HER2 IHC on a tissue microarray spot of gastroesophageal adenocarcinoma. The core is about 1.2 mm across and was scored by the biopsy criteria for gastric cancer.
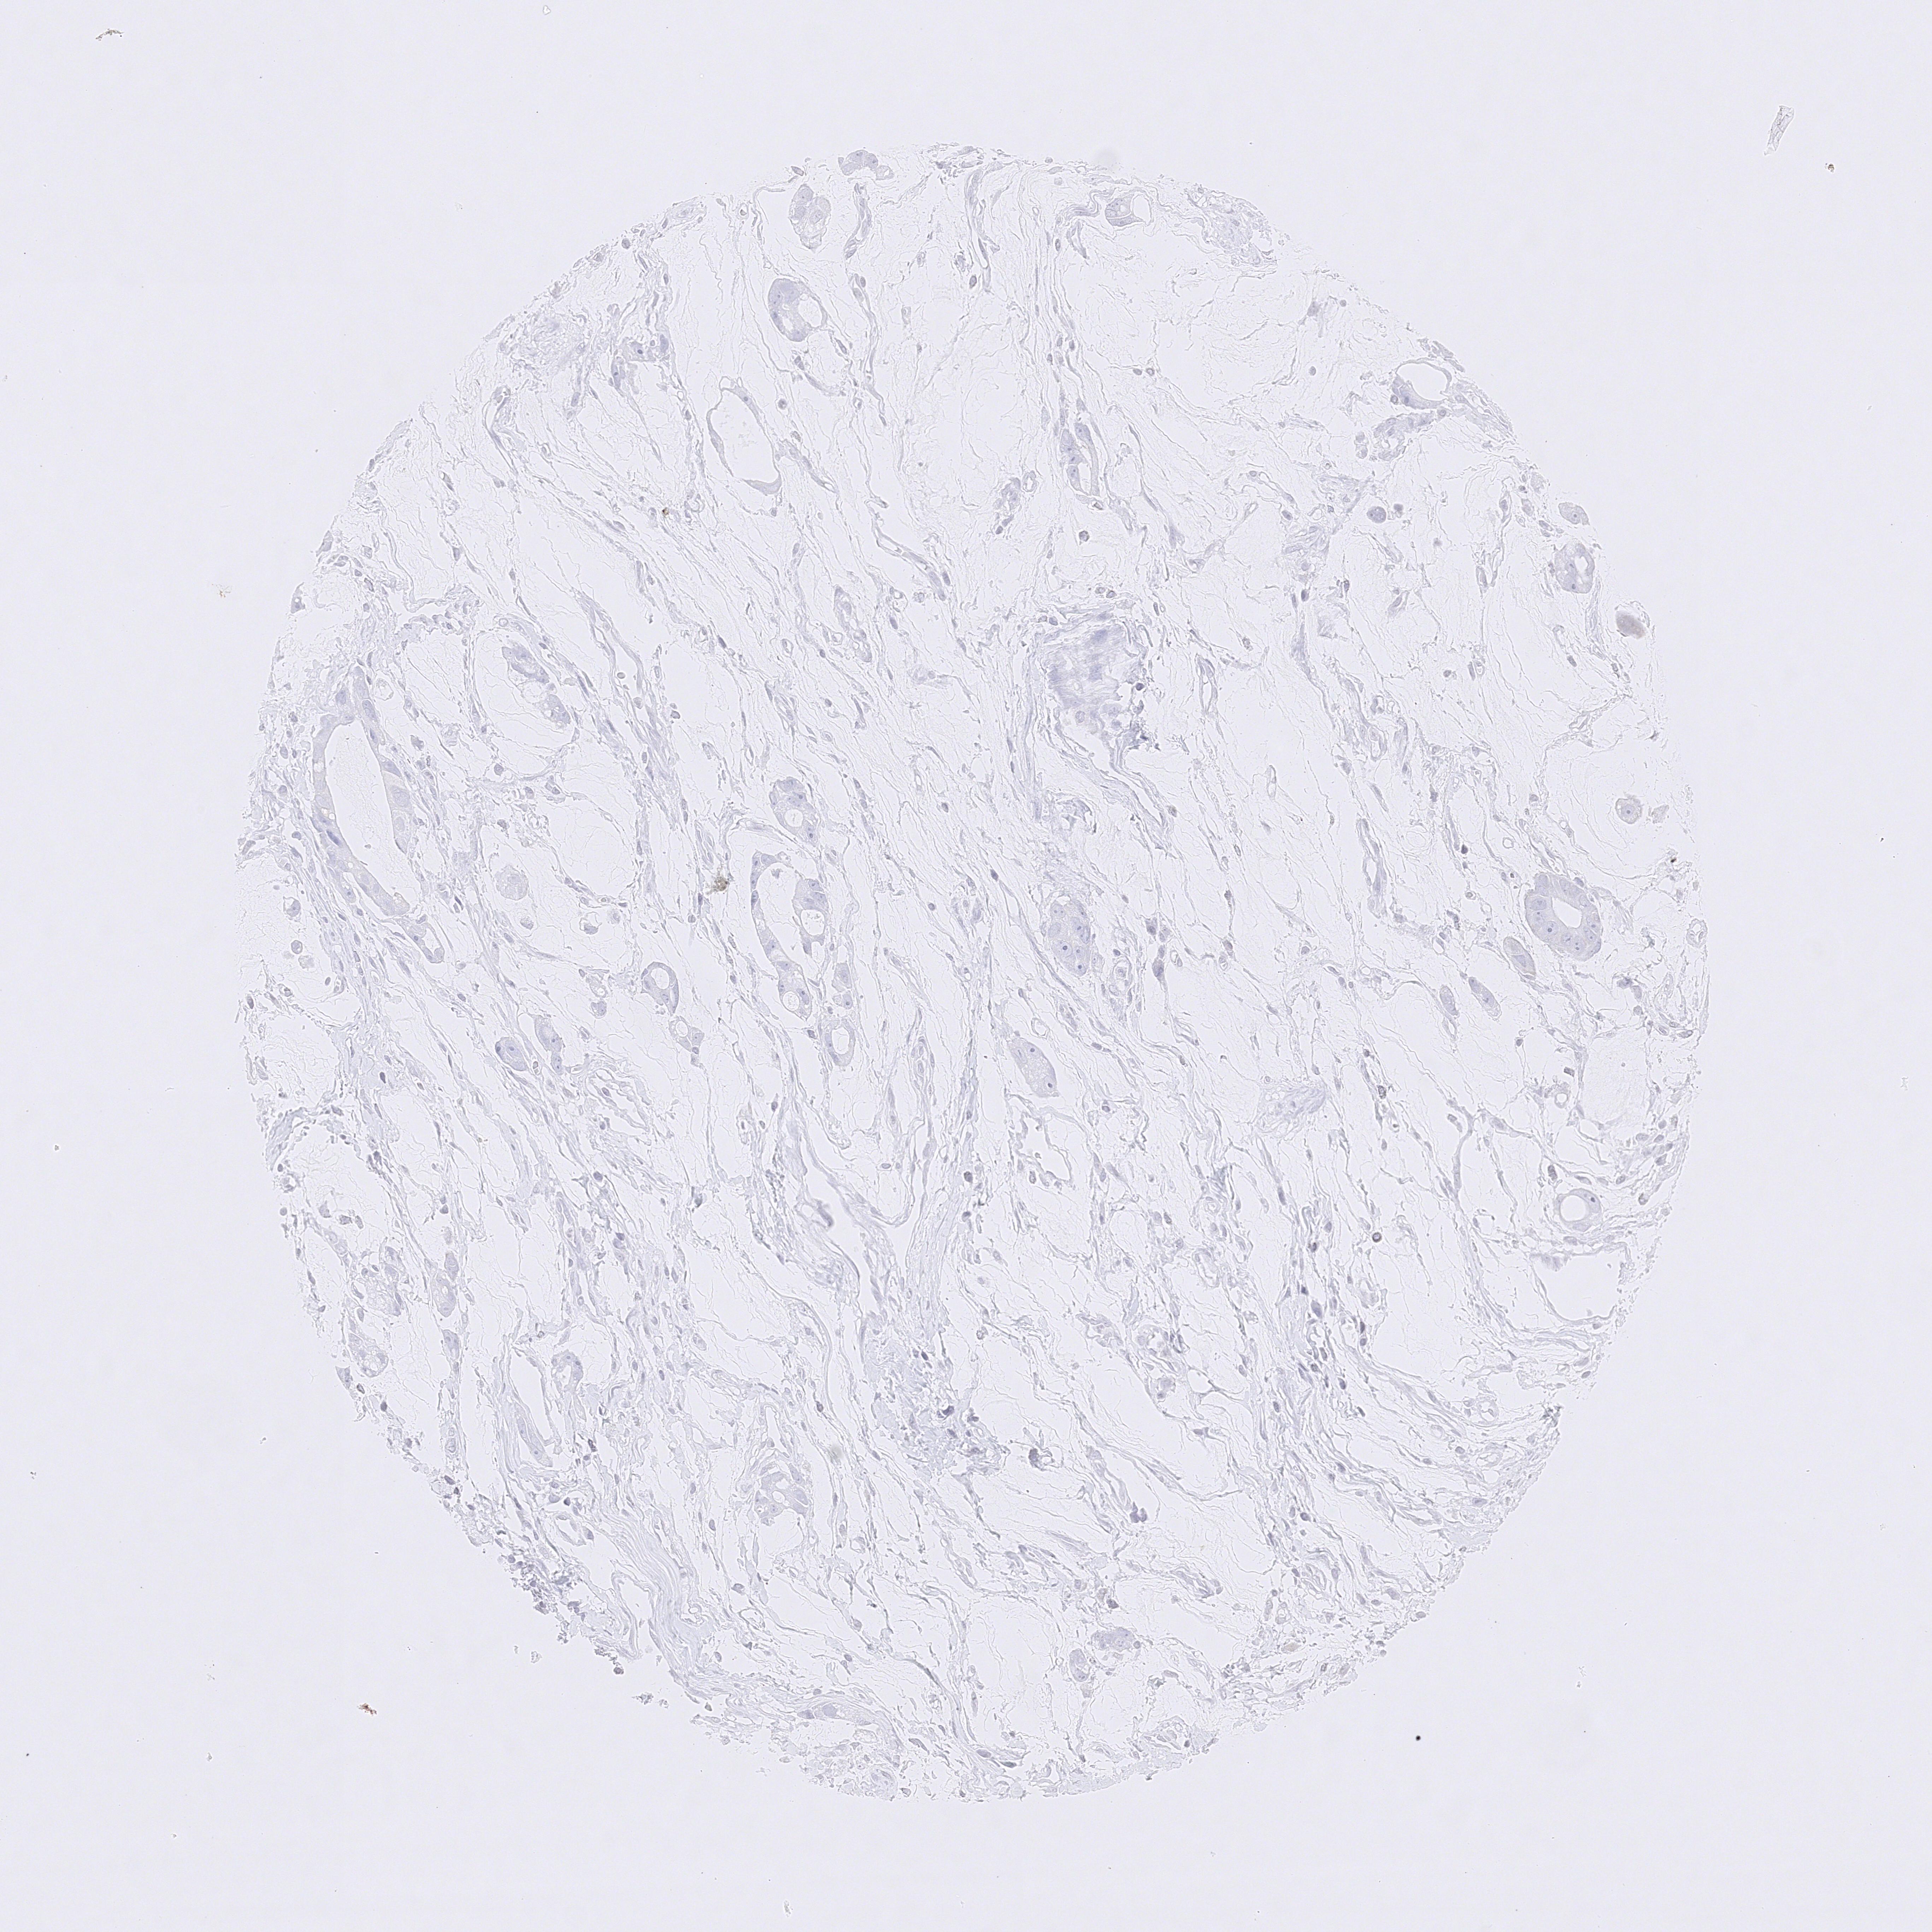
IHC score: 0
Interpretation: negative